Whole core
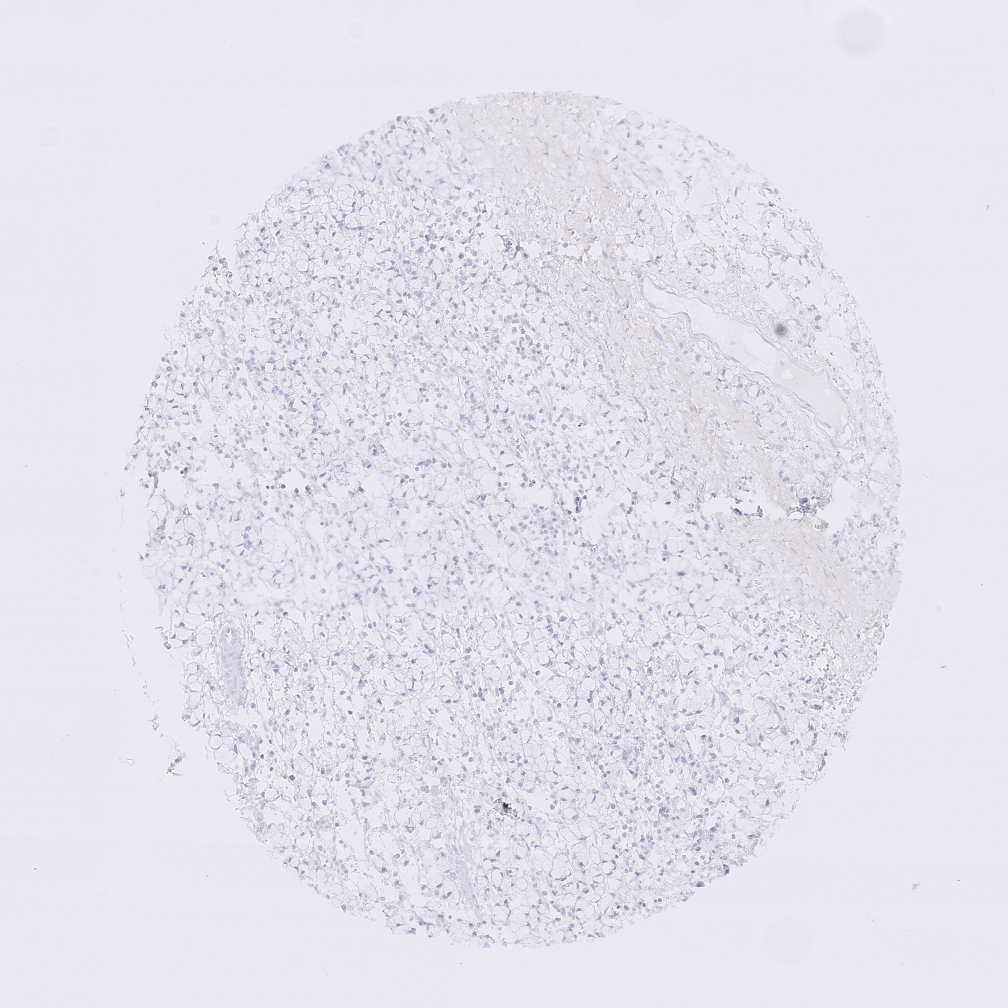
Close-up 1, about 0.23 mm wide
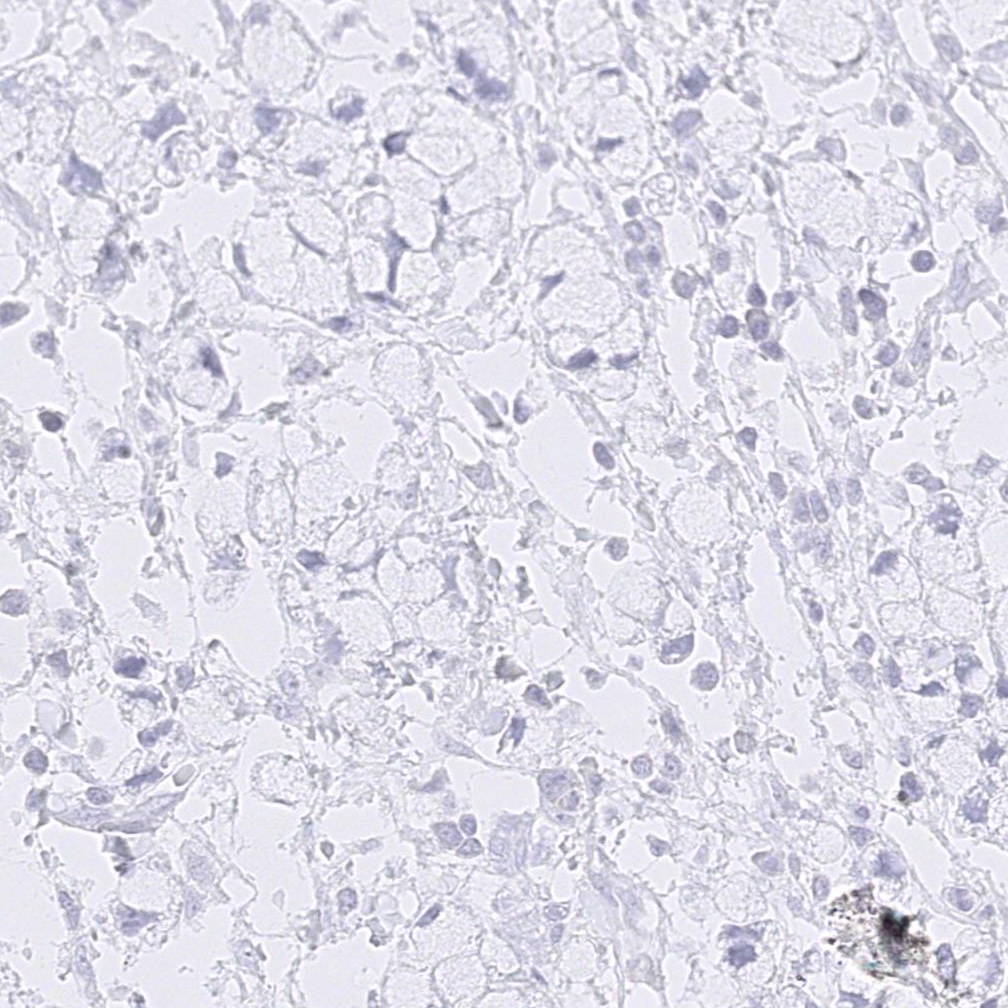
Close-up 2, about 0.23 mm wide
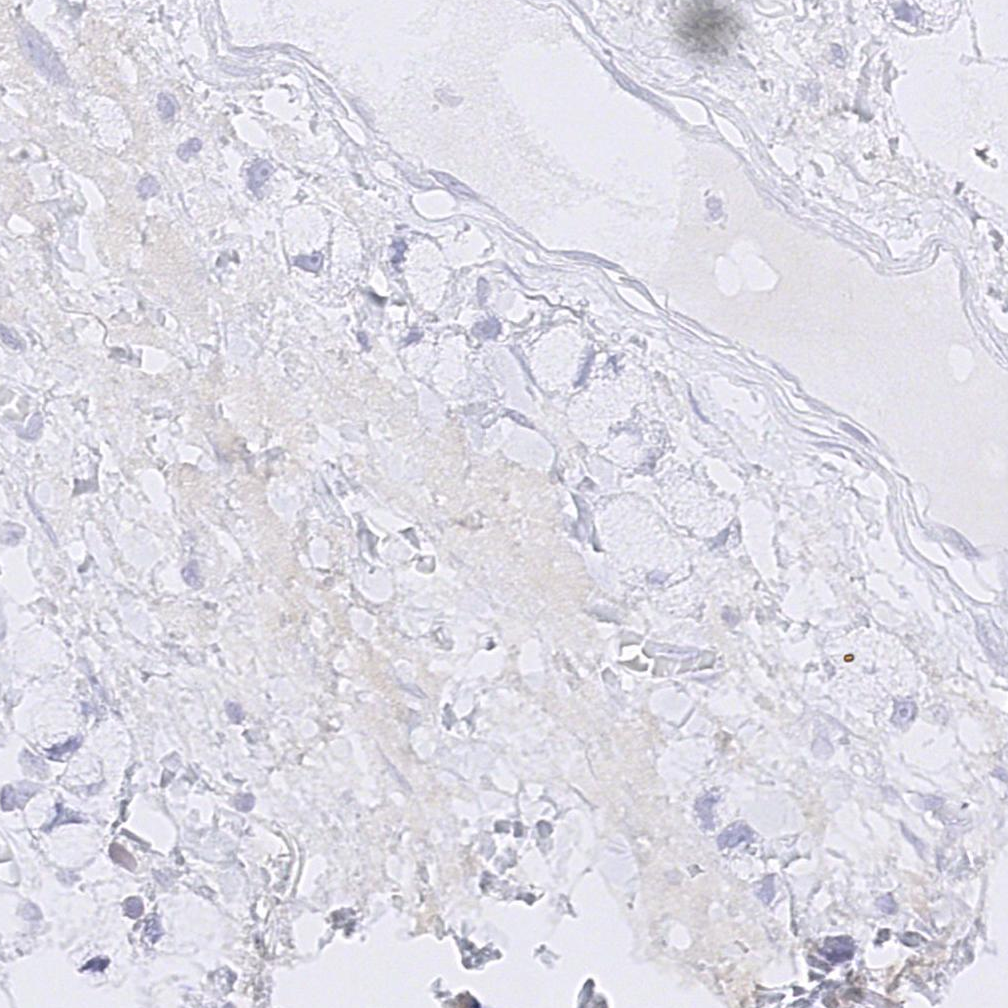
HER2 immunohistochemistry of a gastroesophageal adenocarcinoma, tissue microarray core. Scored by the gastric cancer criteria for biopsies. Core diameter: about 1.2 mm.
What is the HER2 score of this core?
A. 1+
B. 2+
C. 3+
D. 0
D. 0